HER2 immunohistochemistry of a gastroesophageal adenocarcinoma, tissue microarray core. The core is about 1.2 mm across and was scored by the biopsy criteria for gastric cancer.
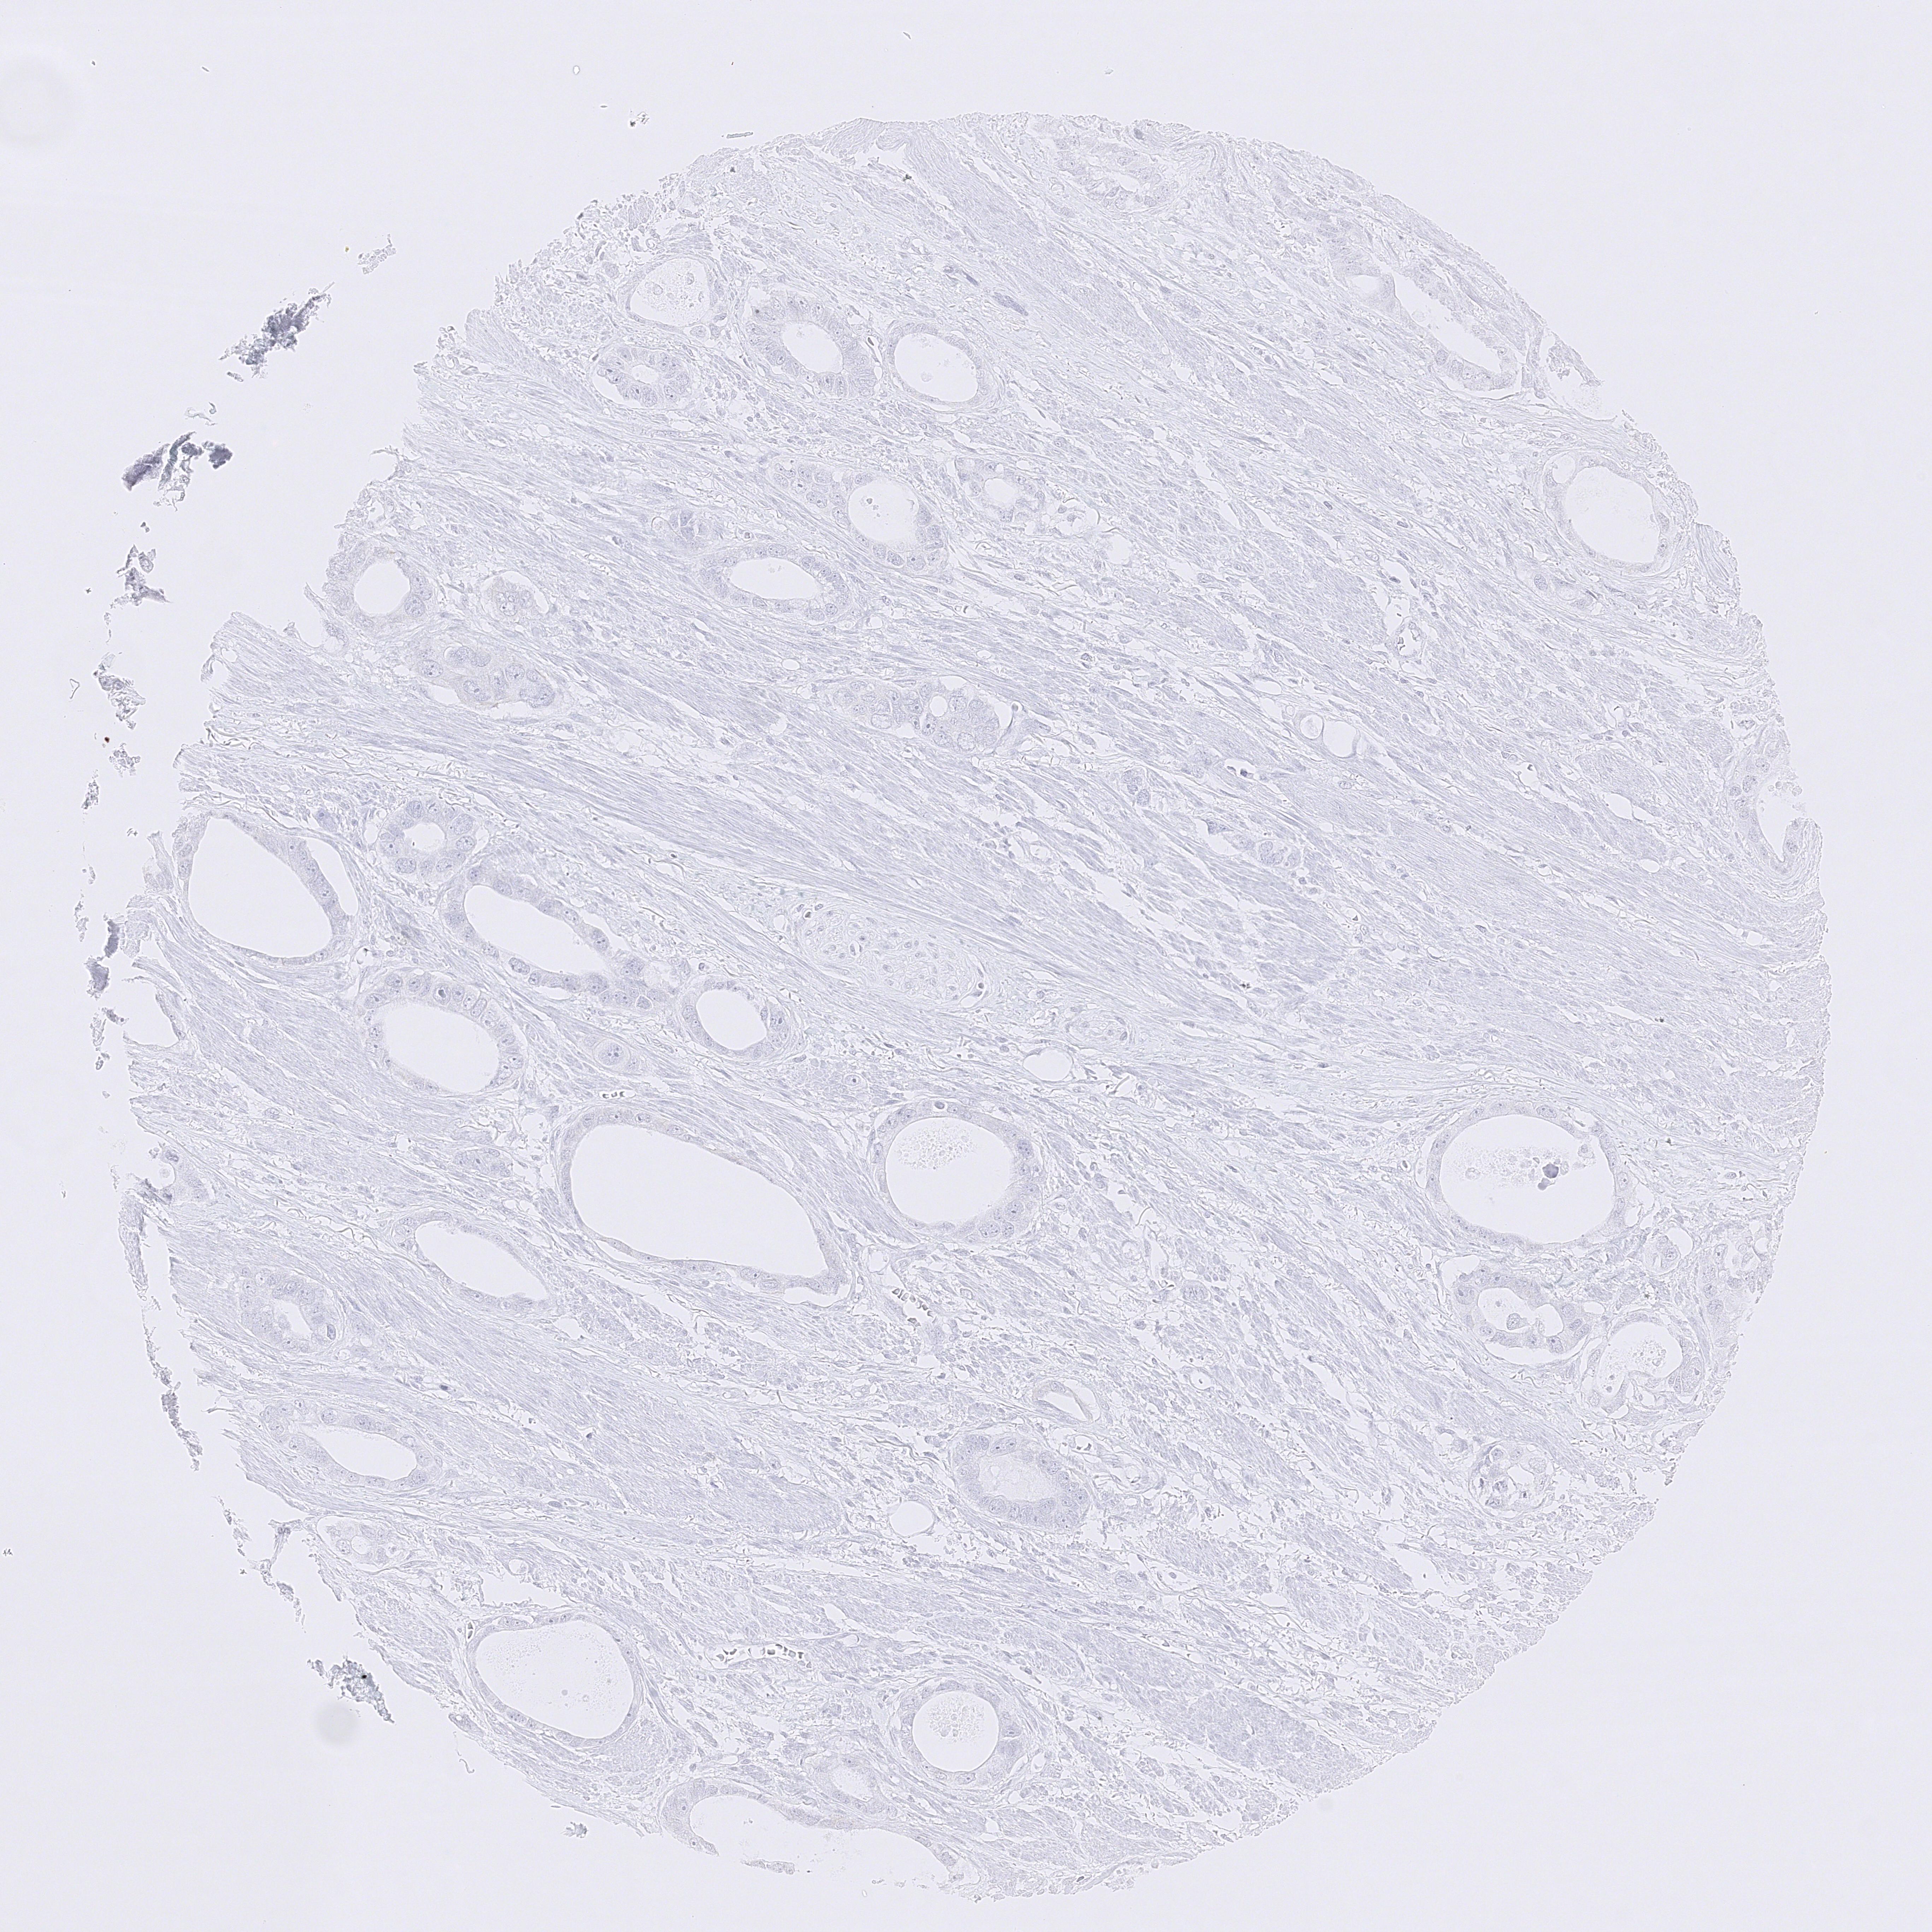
IHC score: 0
Interpretation: negative